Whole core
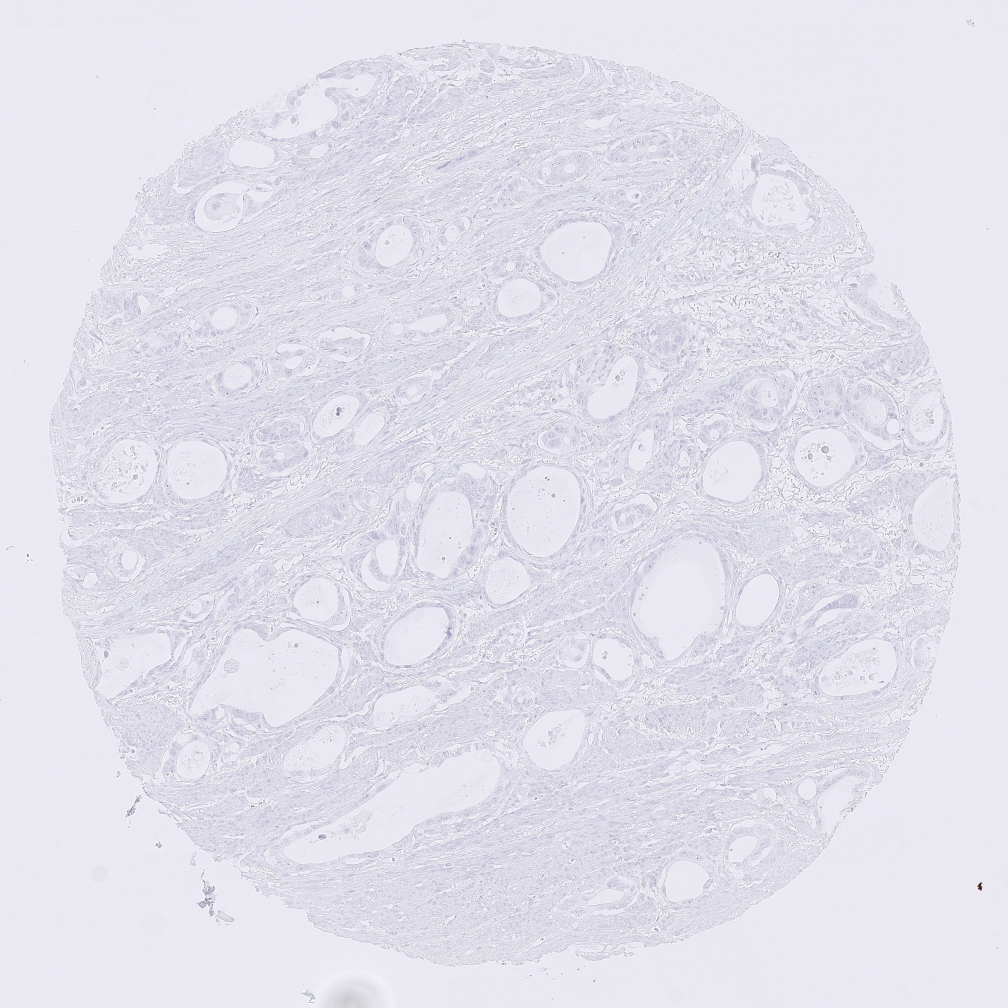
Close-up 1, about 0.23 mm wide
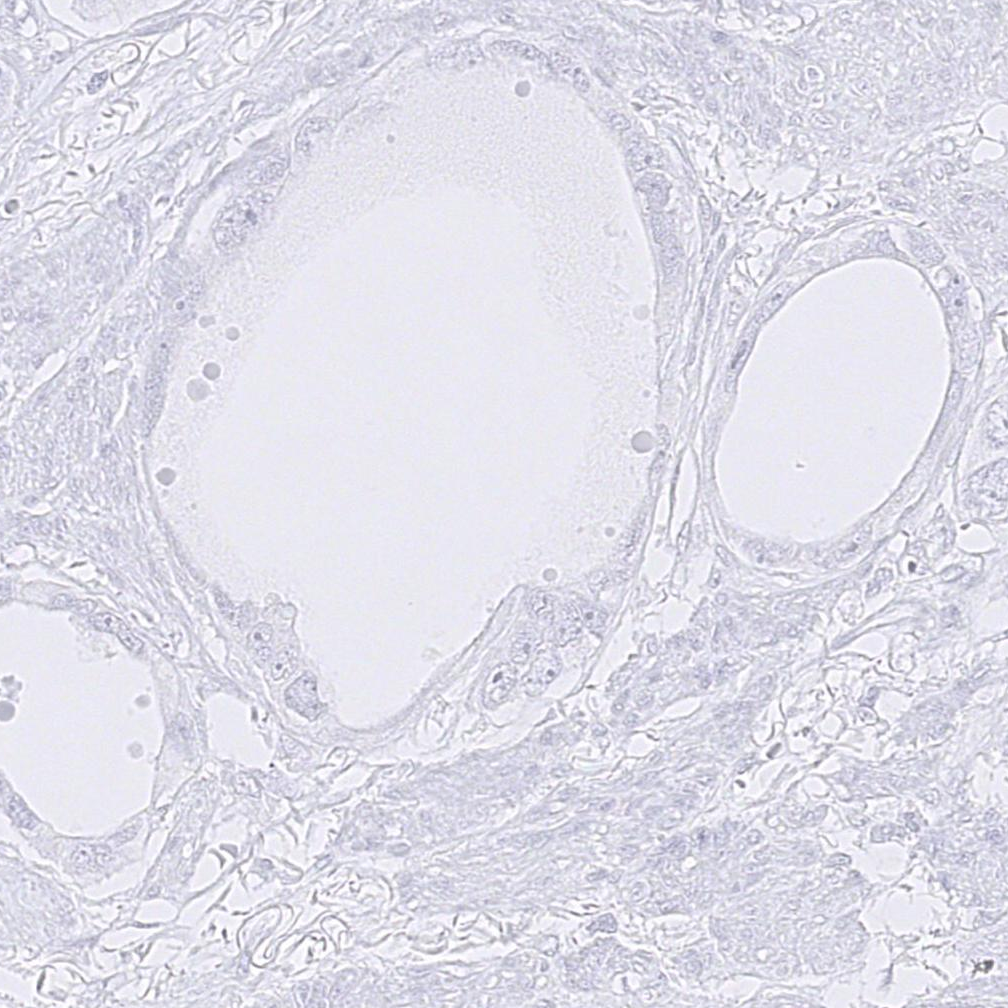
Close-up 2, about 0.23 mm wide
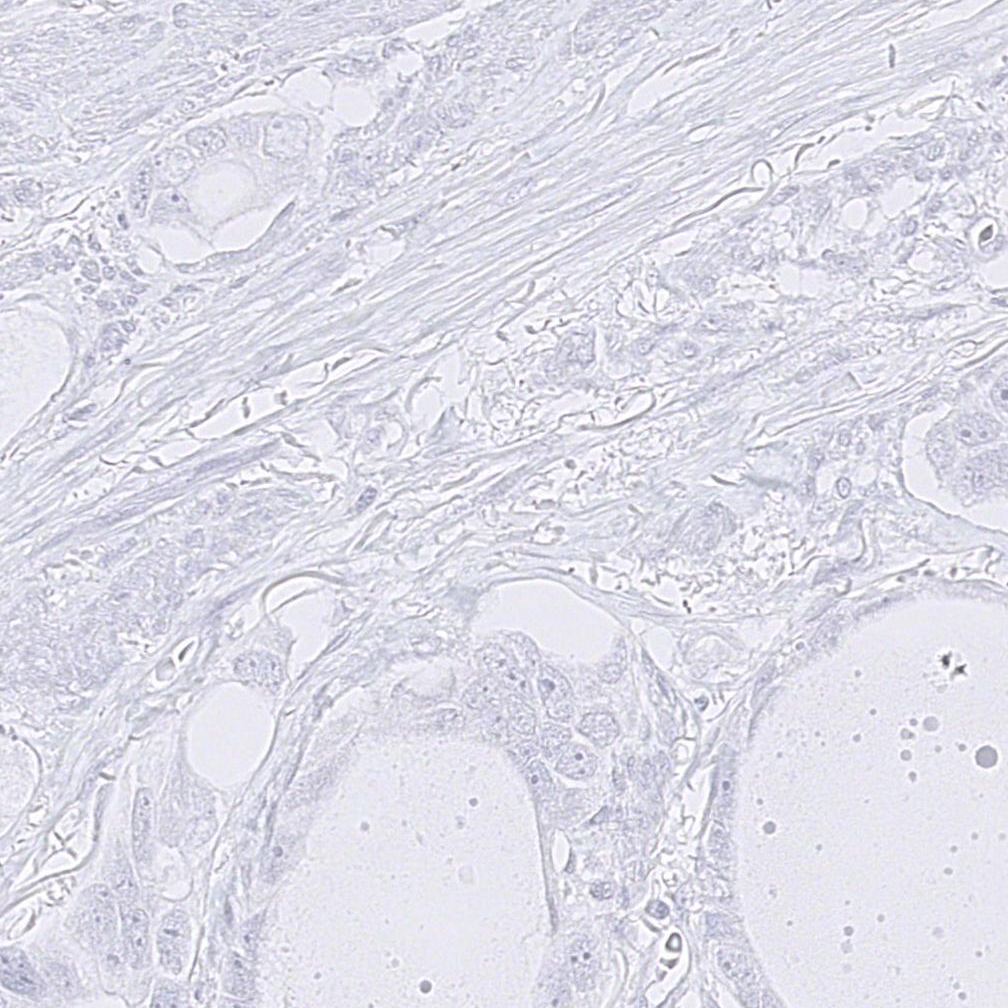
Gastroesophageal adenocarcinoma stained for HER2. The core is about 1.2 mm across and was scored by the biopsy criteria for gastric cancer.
IHC score: 0
Interpretation: negative